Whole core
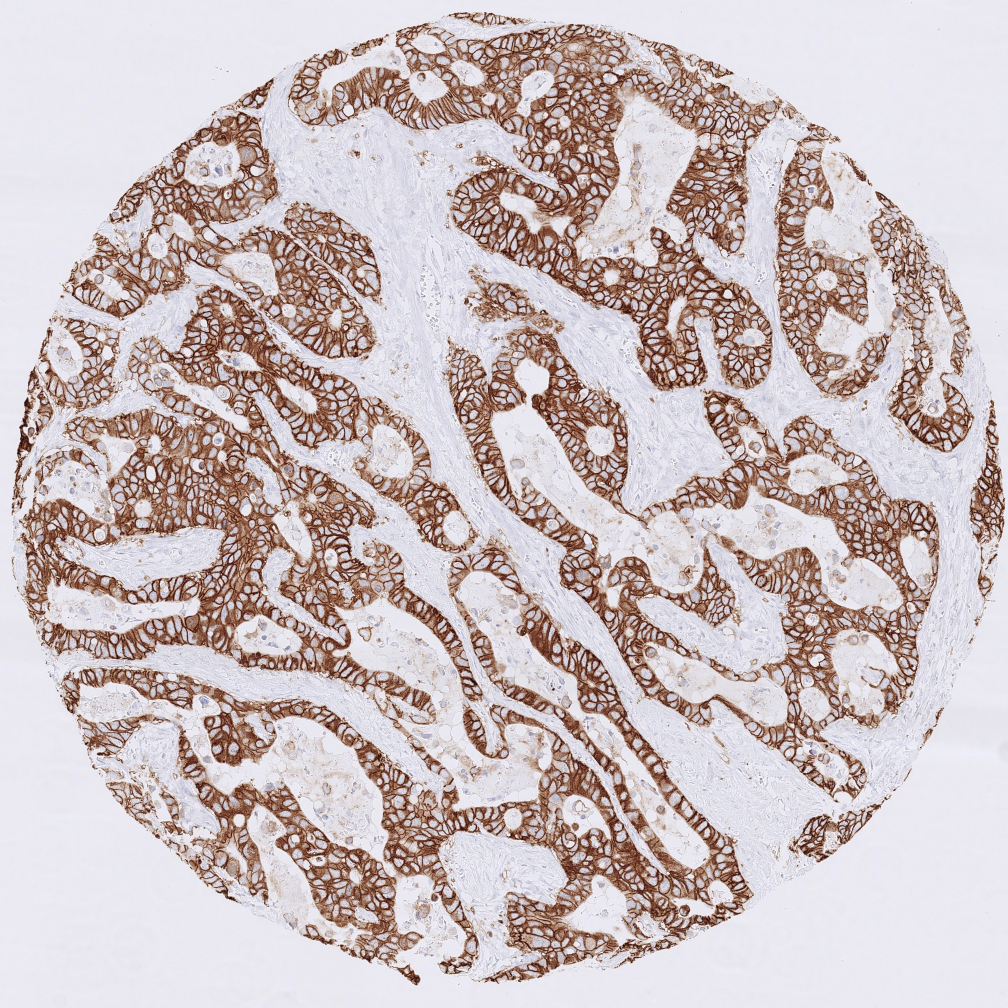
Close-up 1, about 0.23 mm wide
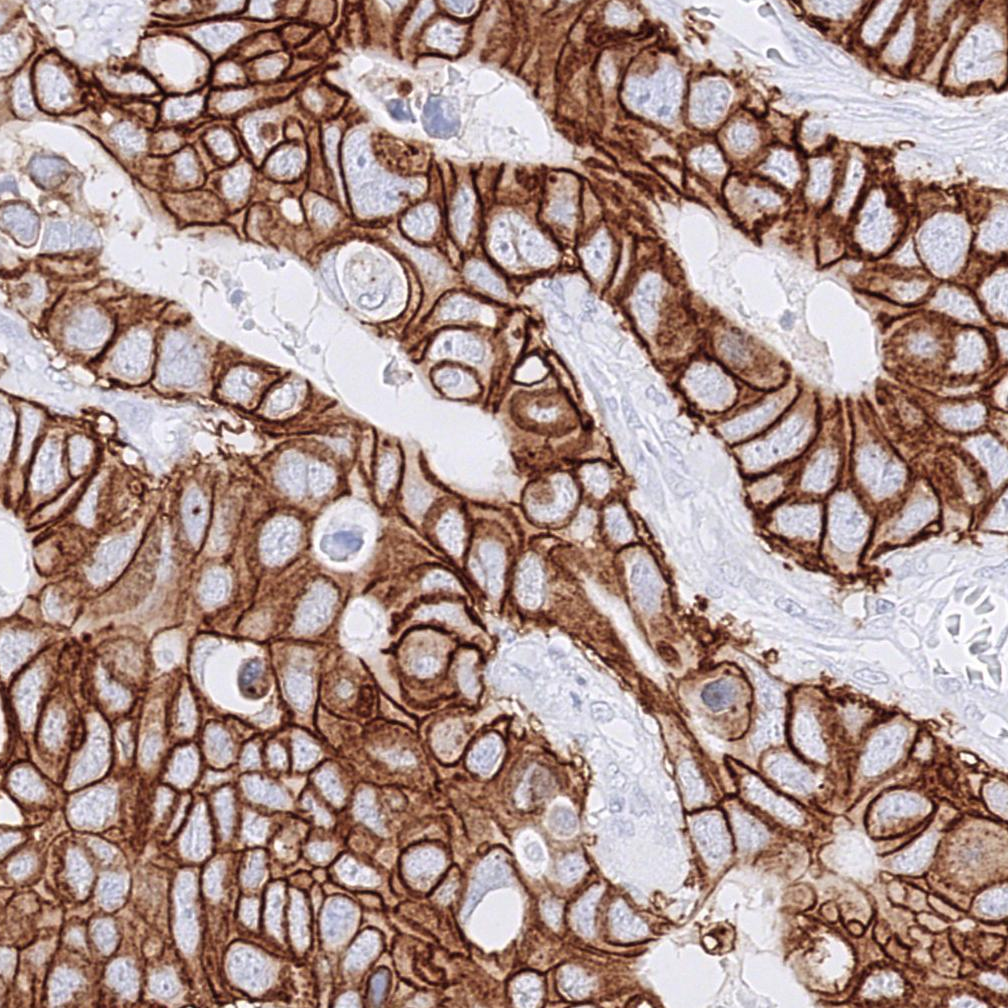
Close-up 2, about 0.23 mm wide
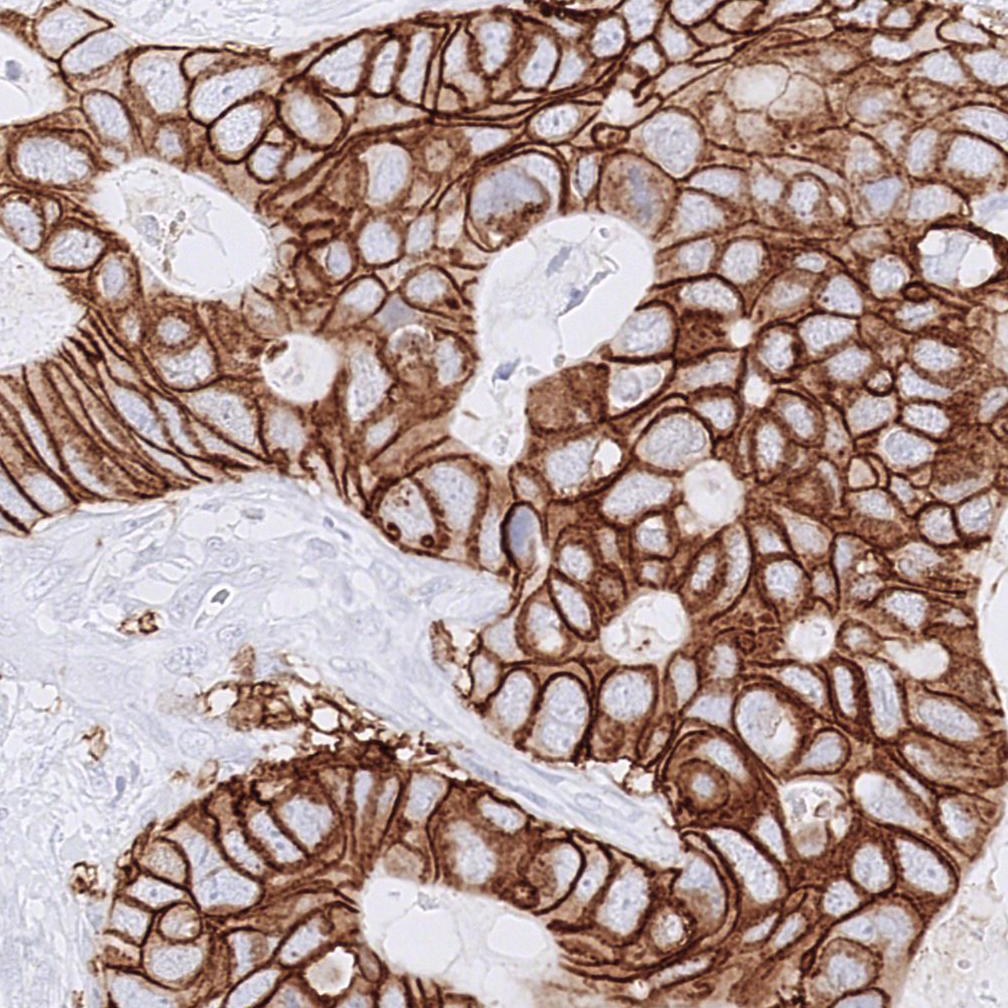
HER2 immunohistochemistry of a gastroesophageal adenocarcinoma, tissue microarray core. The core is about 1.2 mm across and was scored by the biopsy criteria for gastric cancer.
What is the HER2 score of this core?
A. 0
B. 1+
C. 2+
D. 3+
D. 3+